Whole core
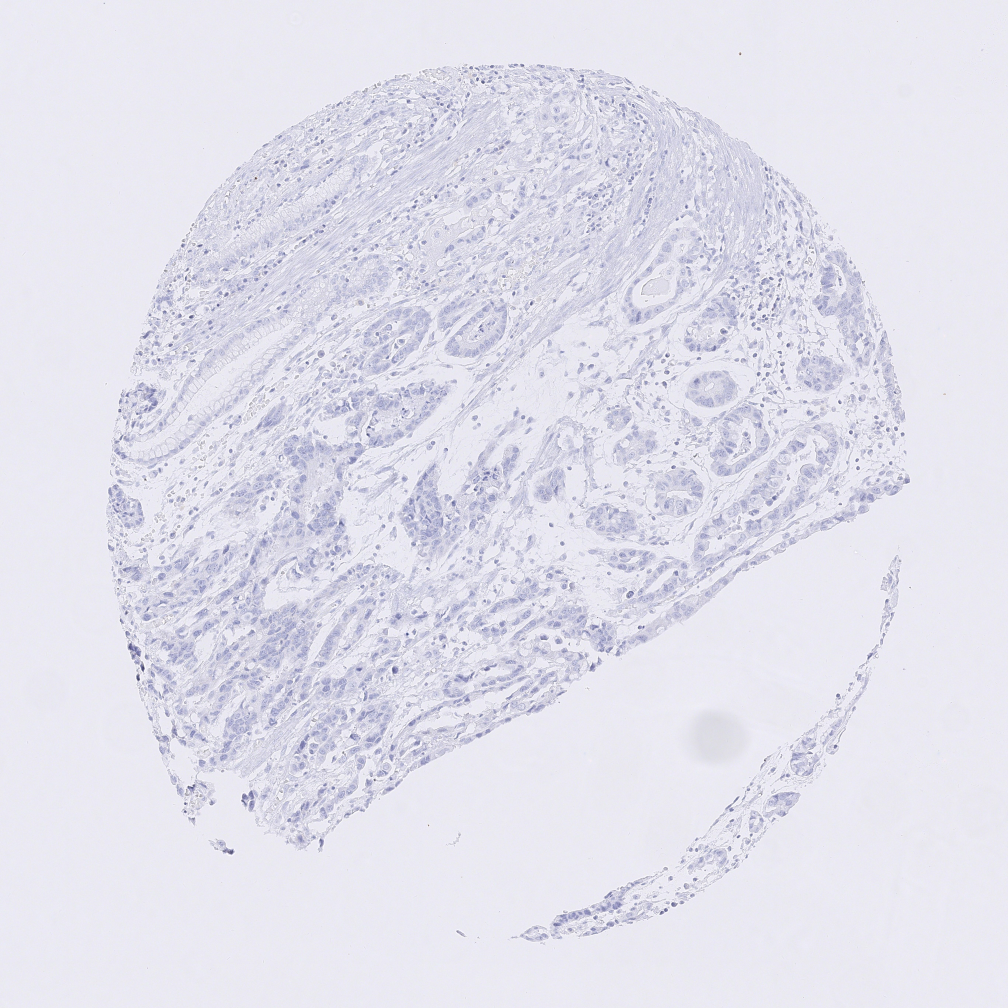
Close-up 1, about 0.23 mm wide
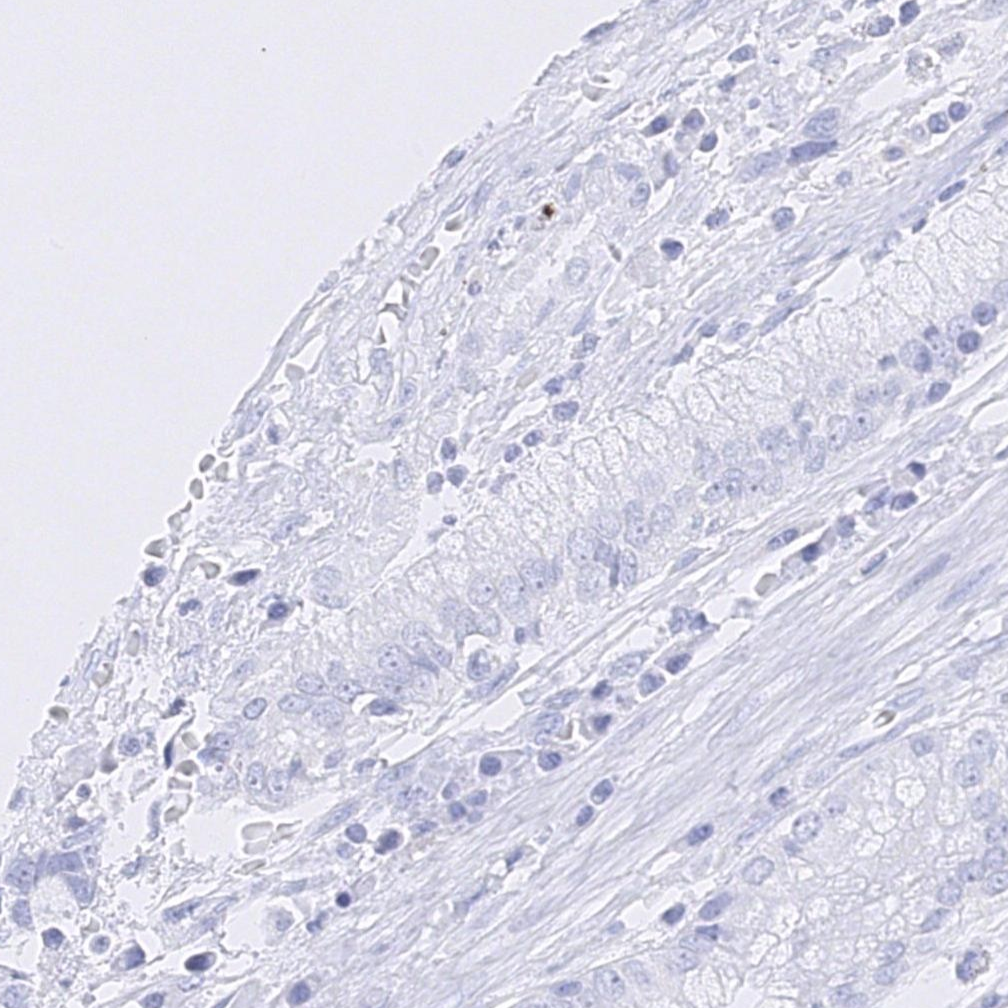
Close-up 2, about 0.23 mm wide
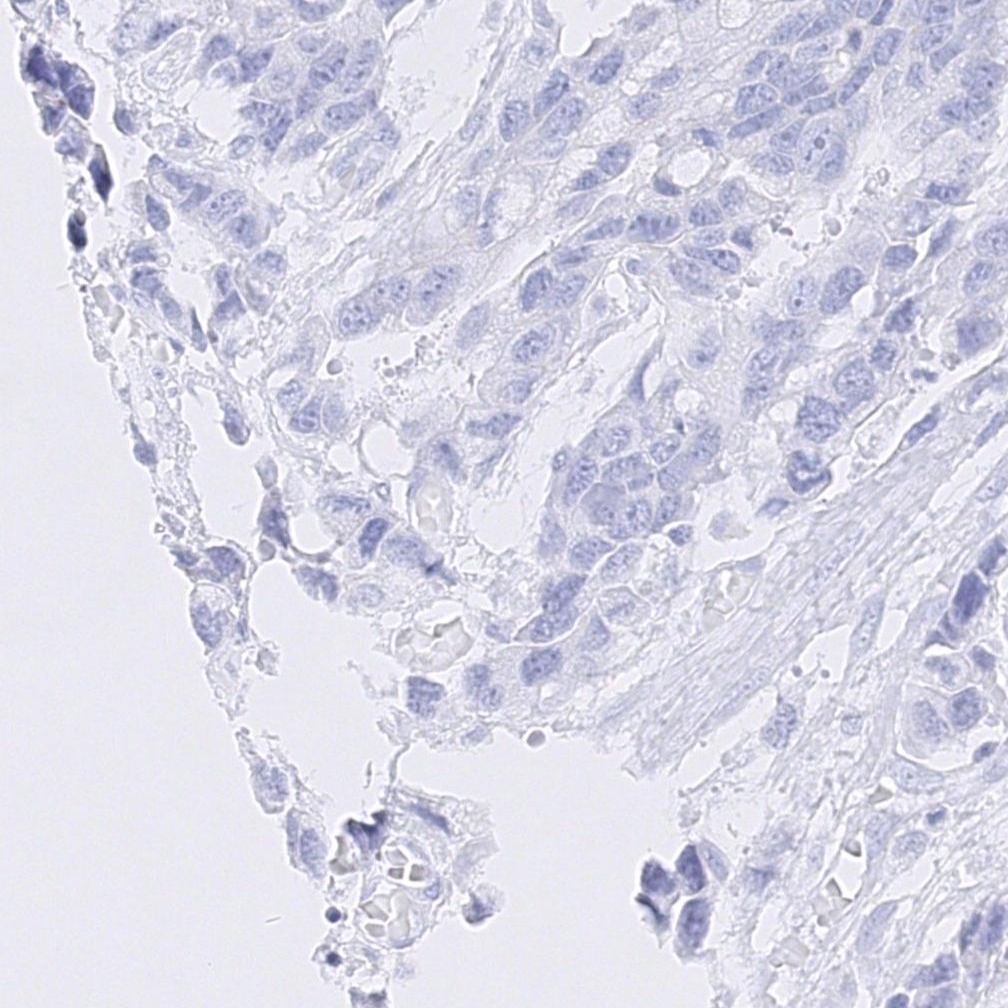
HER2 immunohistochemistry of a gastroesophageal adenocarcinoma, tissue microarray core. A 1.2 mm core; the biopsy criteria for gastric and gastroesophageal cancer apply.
HER2 IHC score: 0 (negative).